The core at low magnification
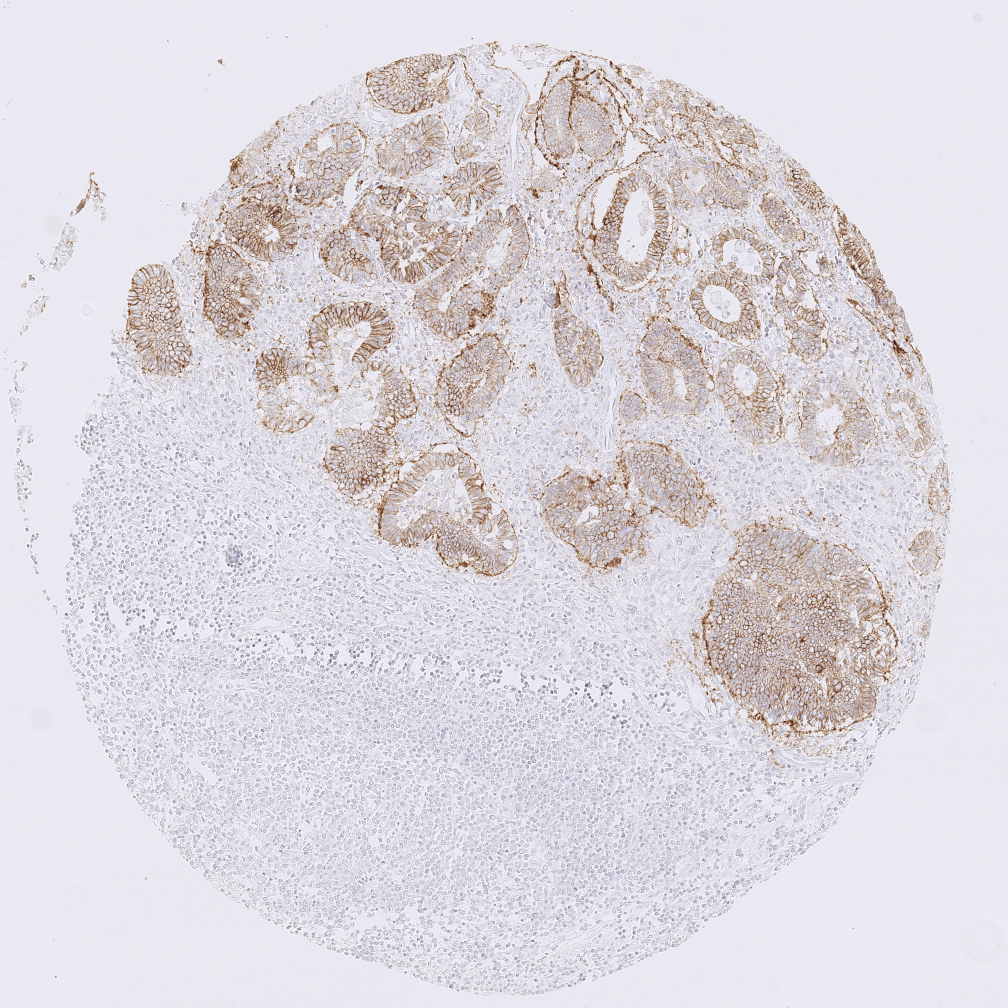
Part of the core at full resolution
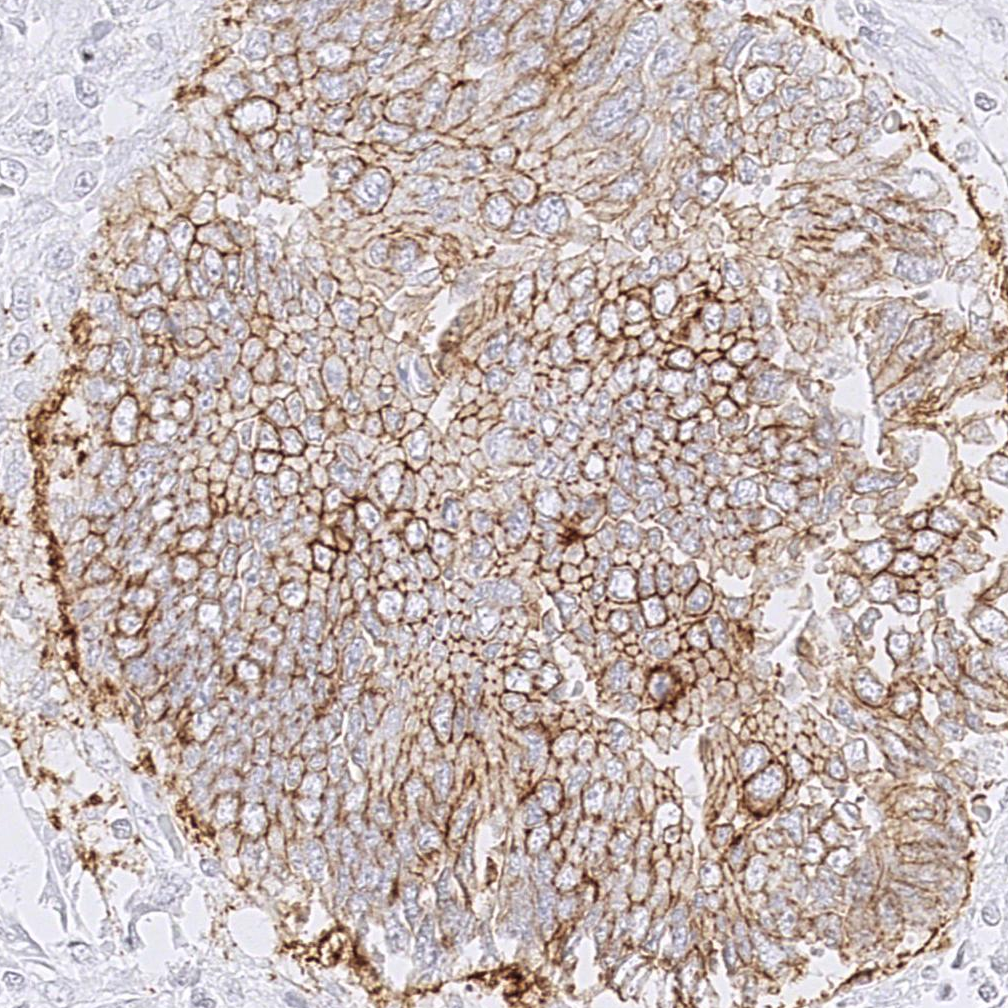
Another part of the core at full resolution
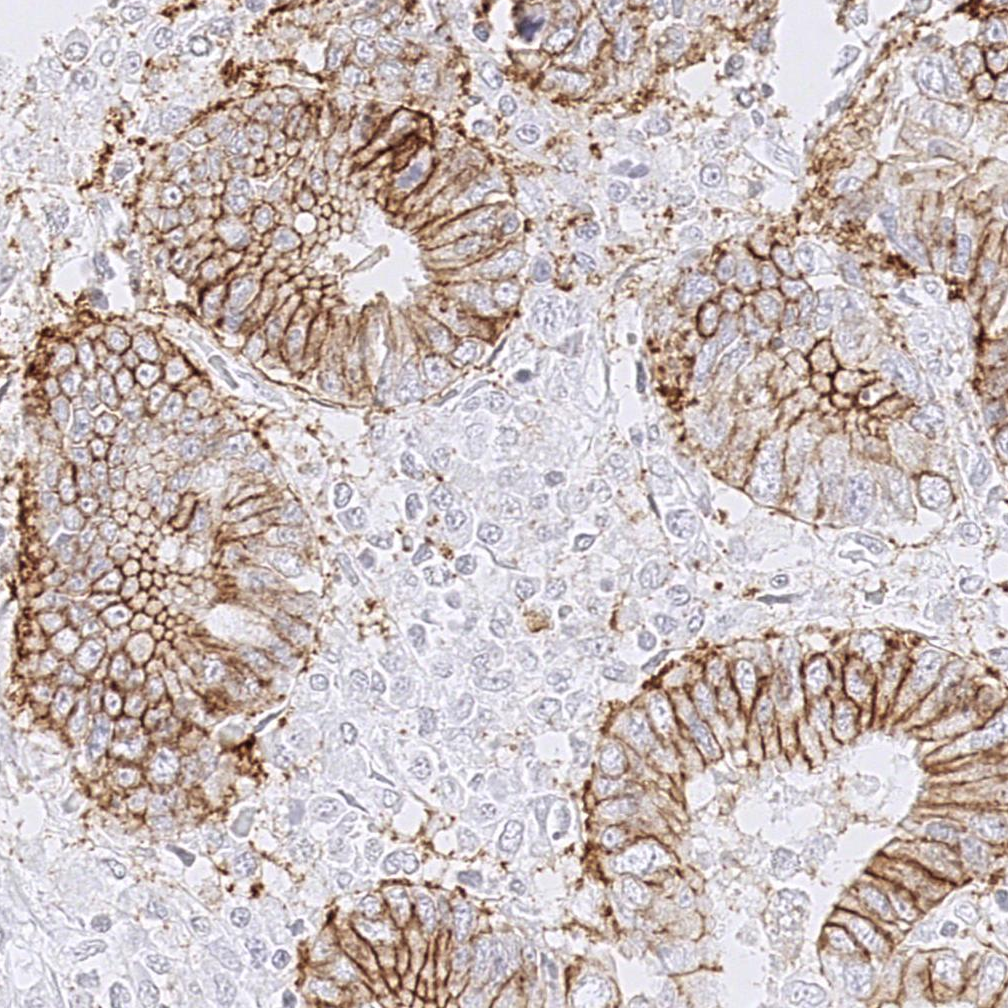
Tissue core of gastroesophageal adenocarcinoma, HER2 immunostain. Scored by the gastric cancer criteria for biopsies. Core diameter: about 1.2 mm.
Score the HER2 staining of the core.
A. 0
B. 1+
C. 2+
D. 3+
D. 3+